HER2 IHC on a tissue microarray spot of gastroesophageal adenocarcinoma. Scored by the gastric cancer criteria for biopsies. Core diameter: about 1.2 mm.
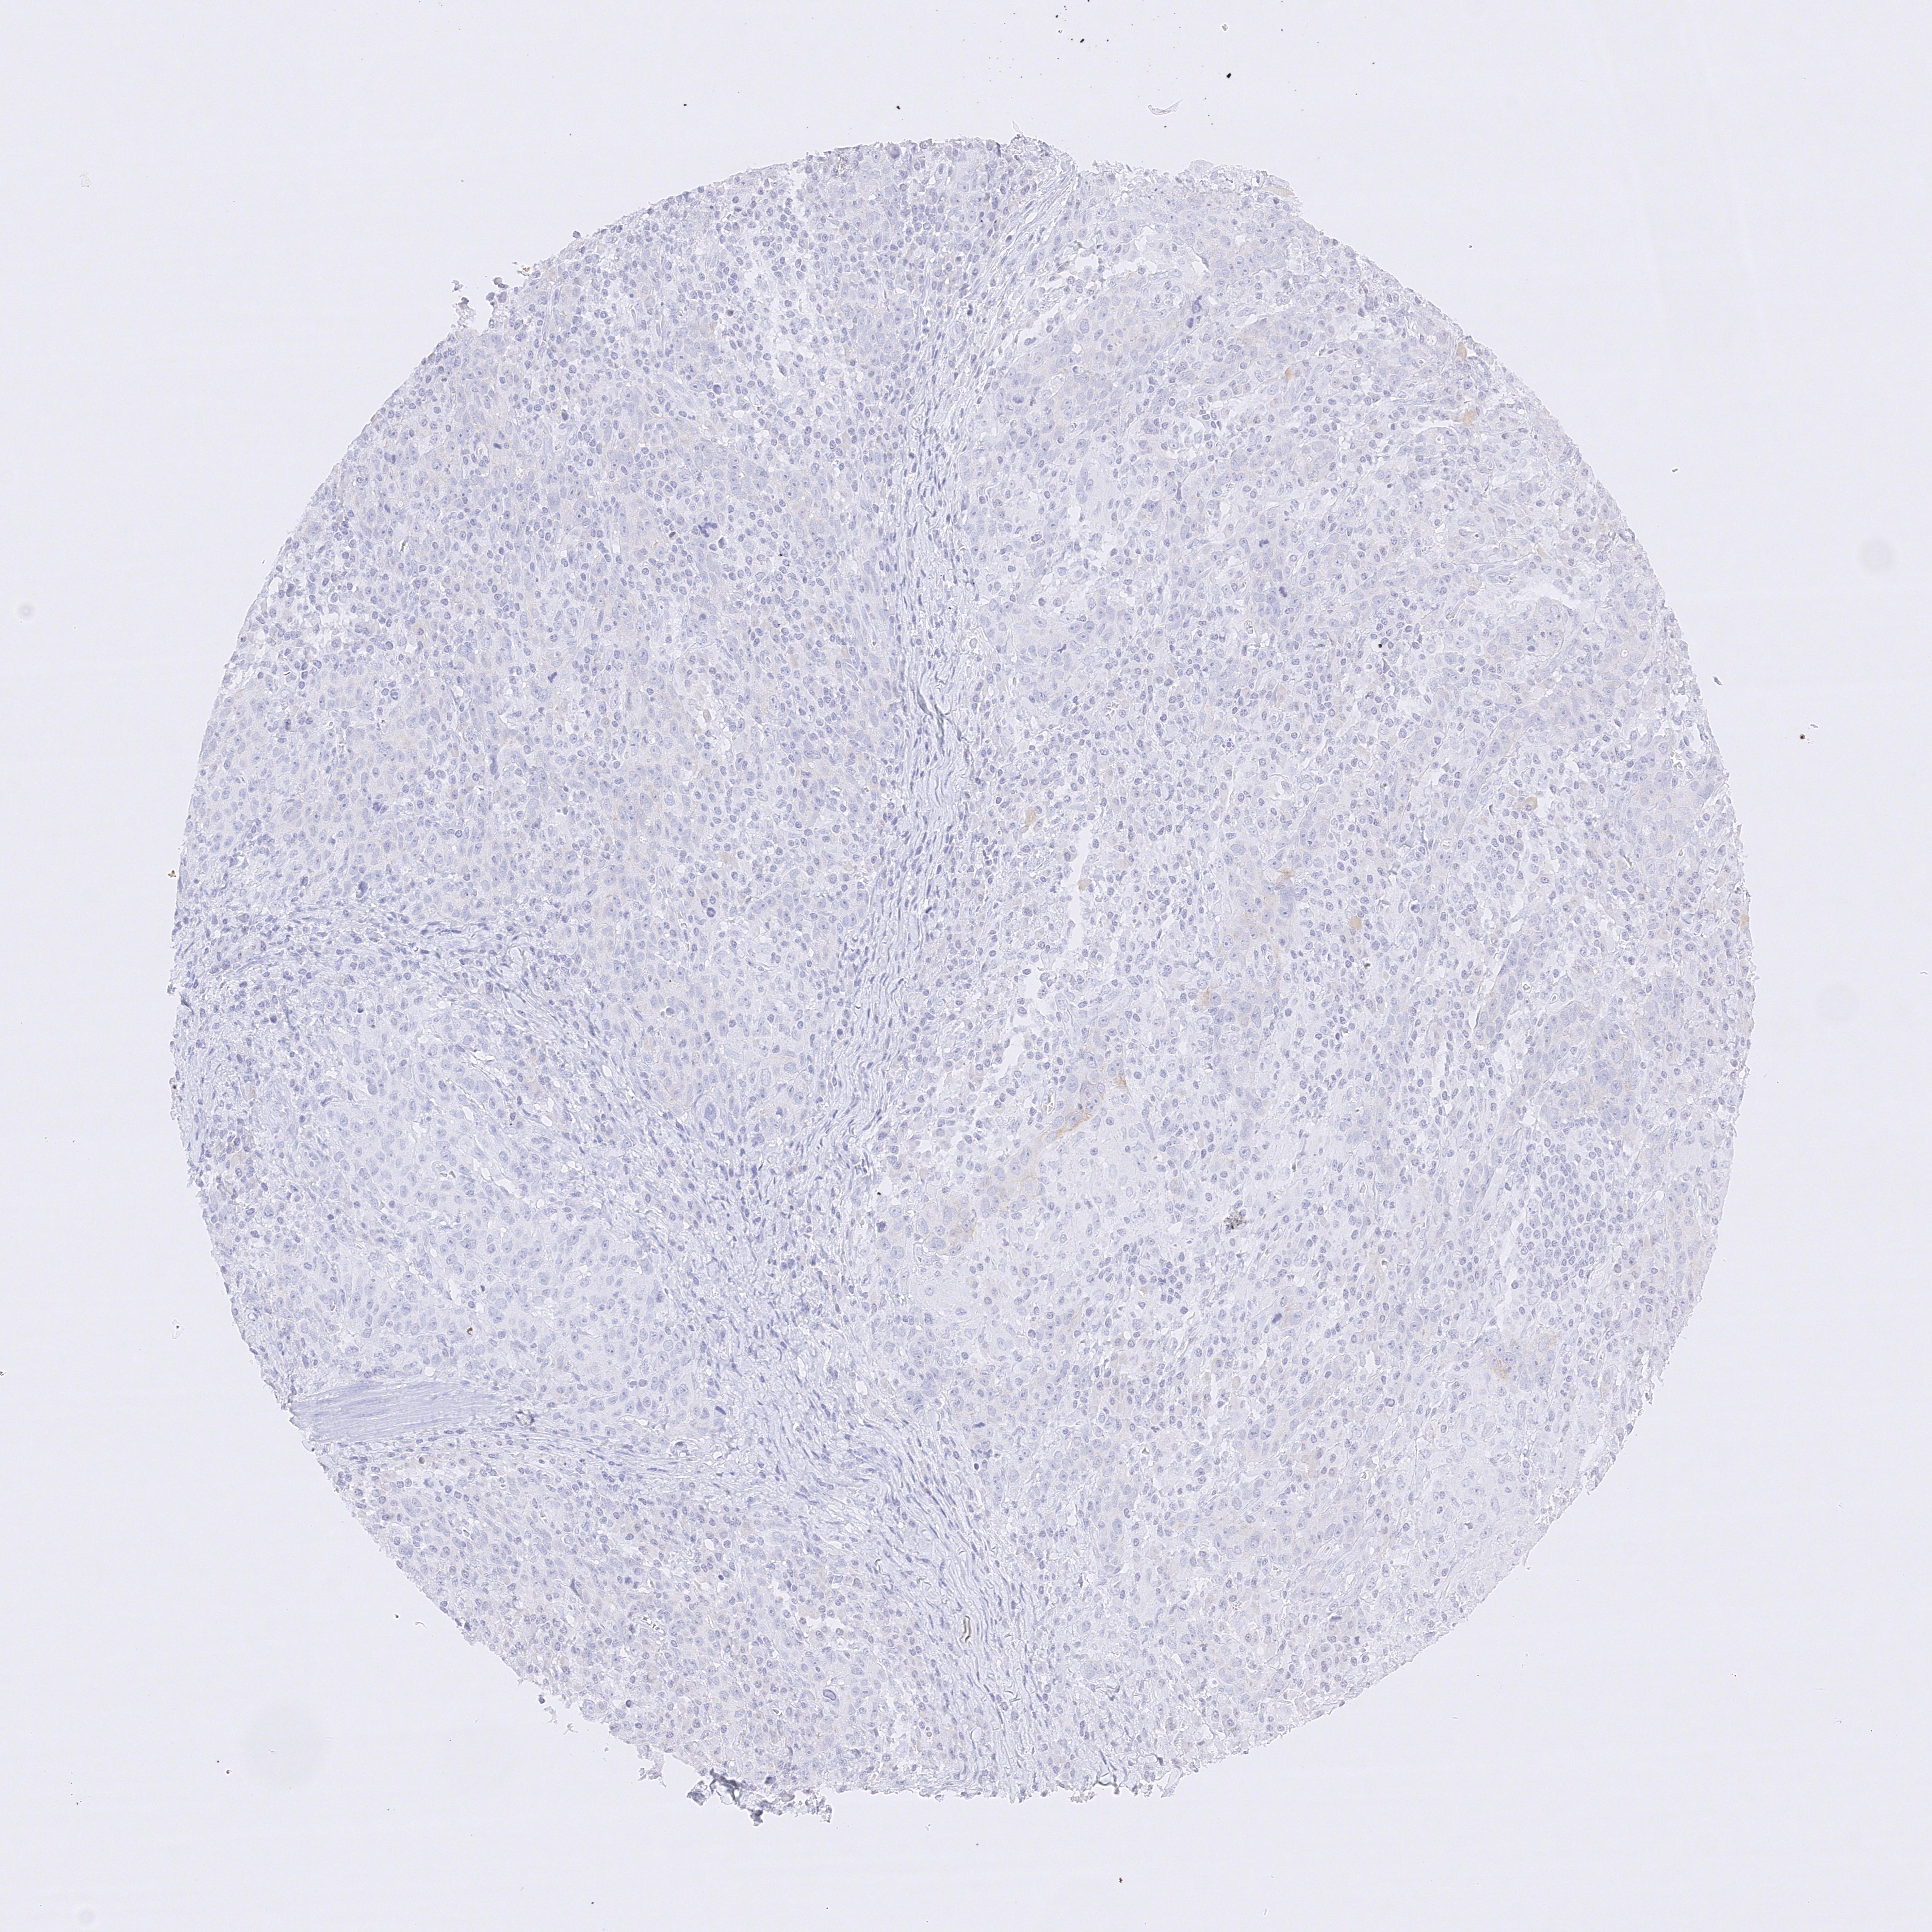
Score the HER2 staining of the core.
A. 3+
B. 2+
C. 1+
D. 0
D. 0